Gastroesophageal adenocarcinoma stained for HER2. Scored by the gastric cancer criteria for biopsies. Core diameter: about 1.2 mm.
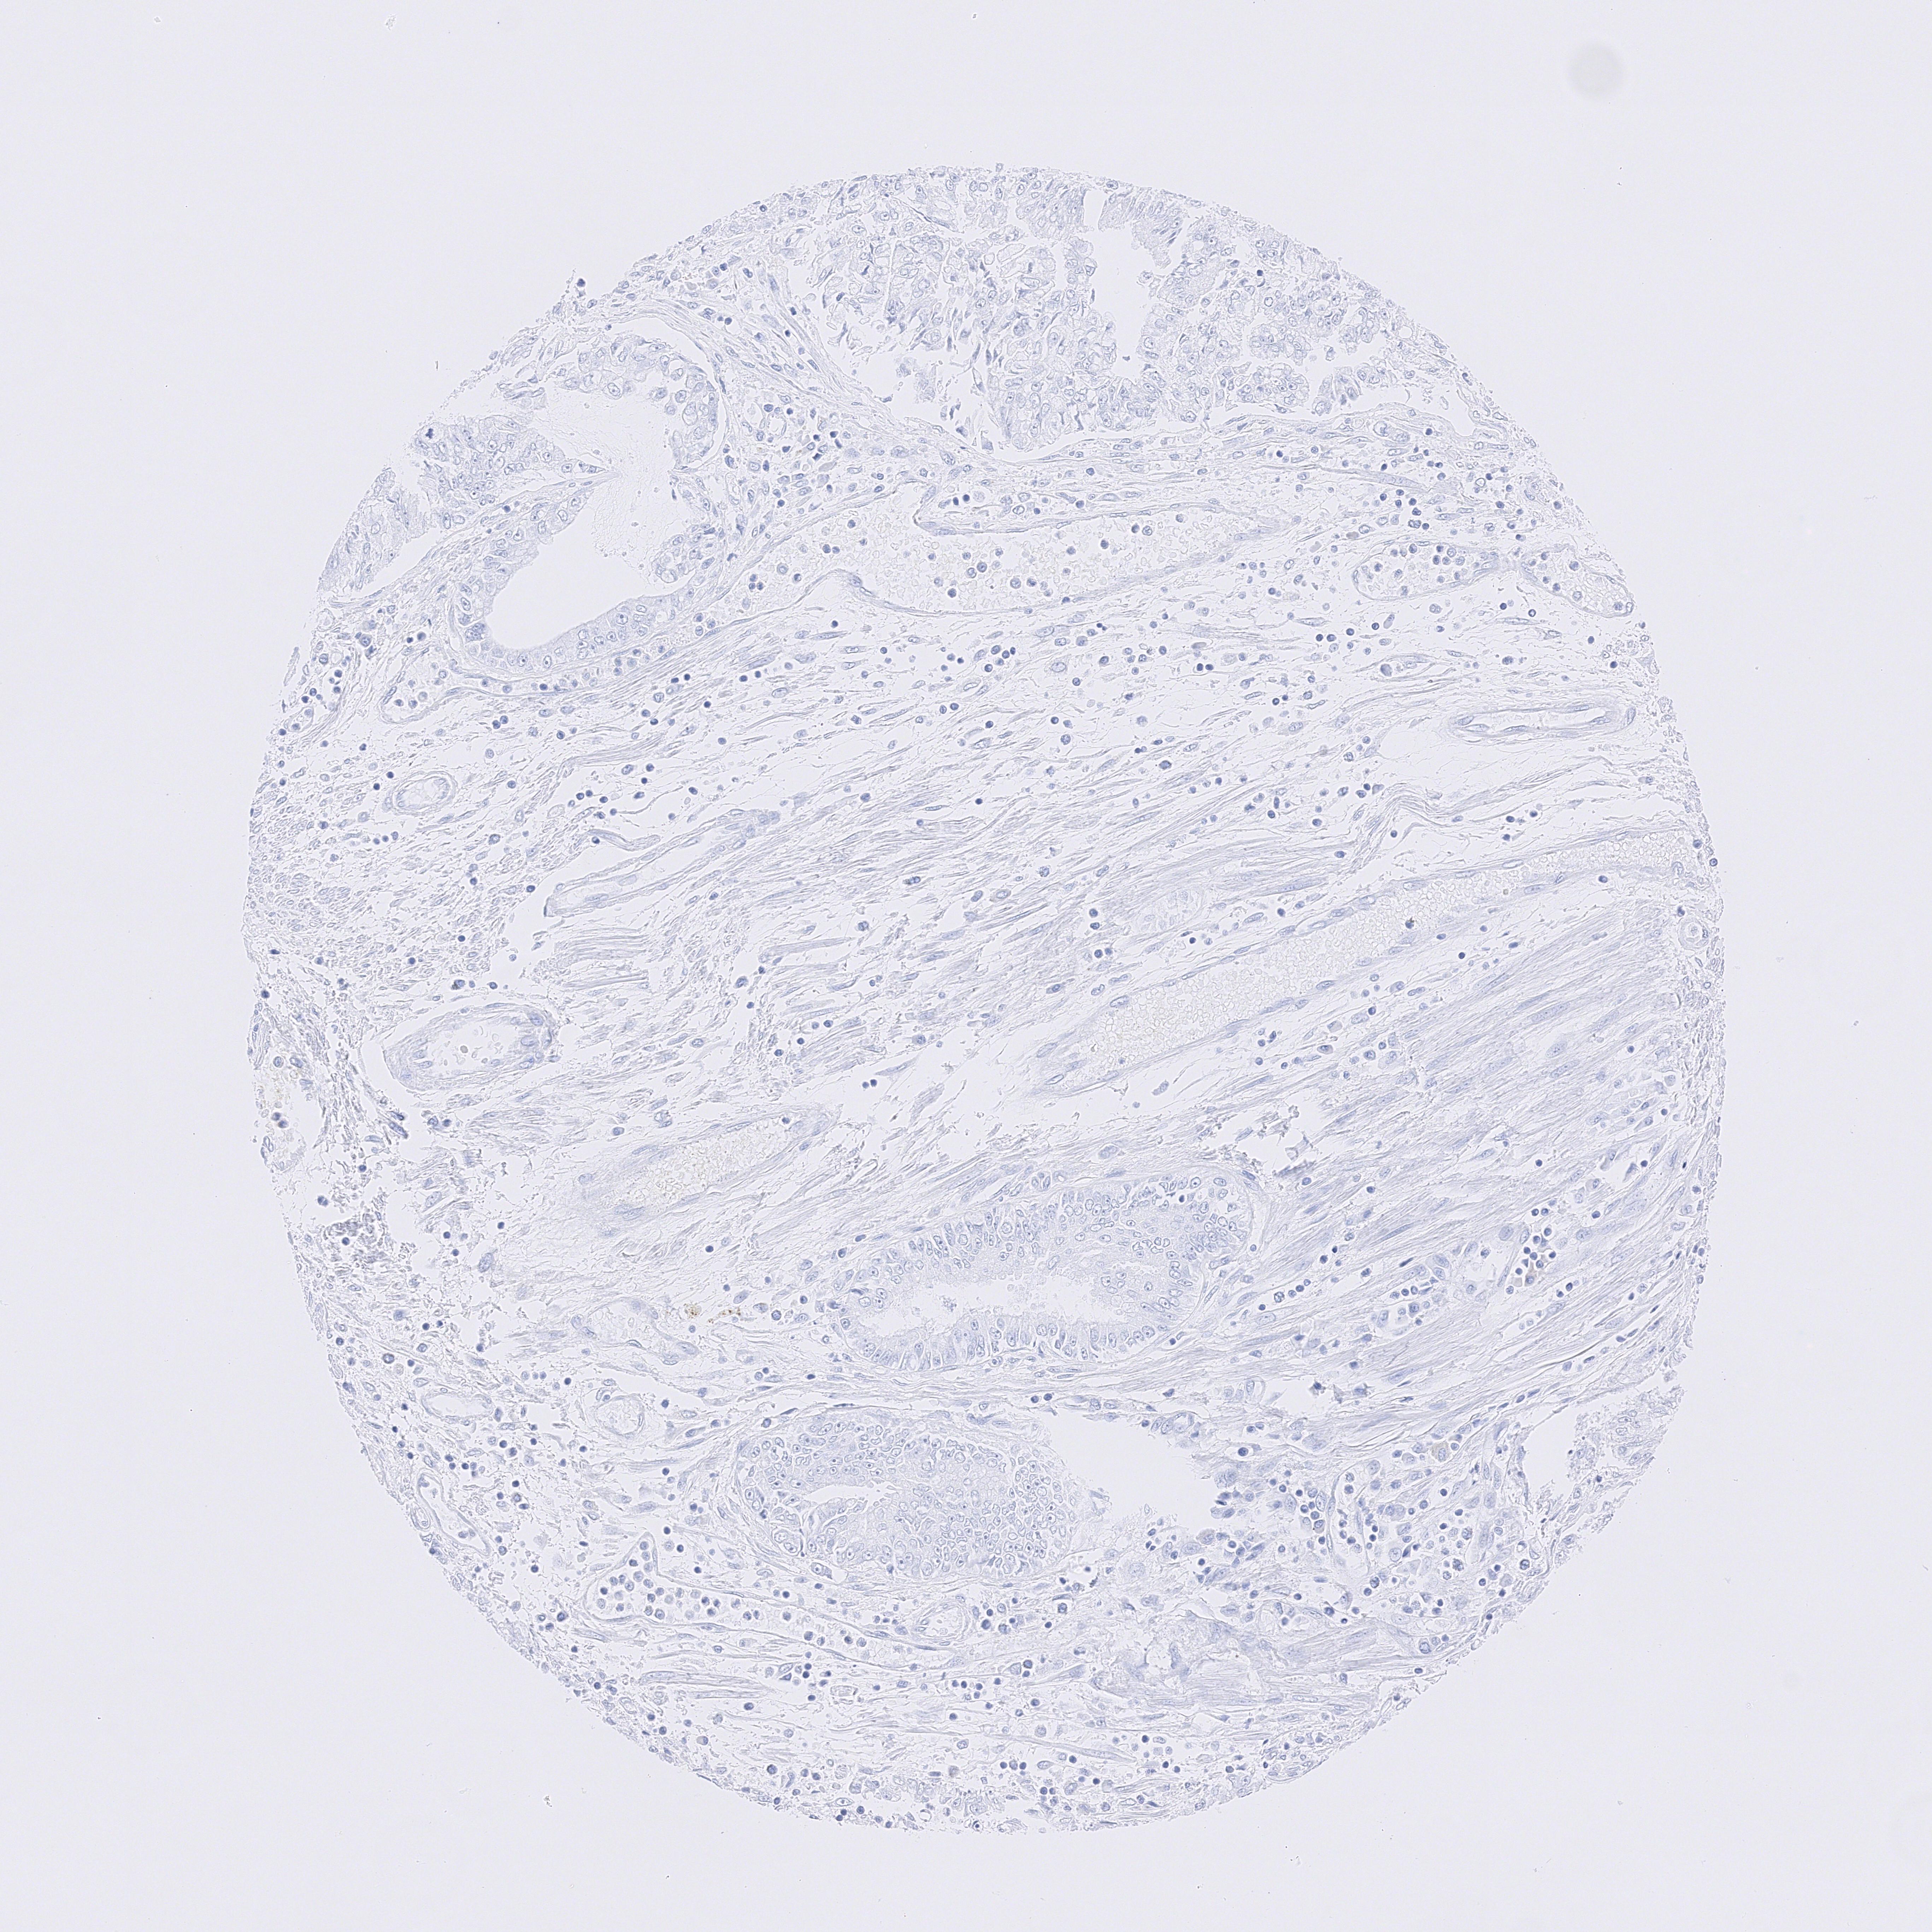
IHC score: 0
Interpretation: negative